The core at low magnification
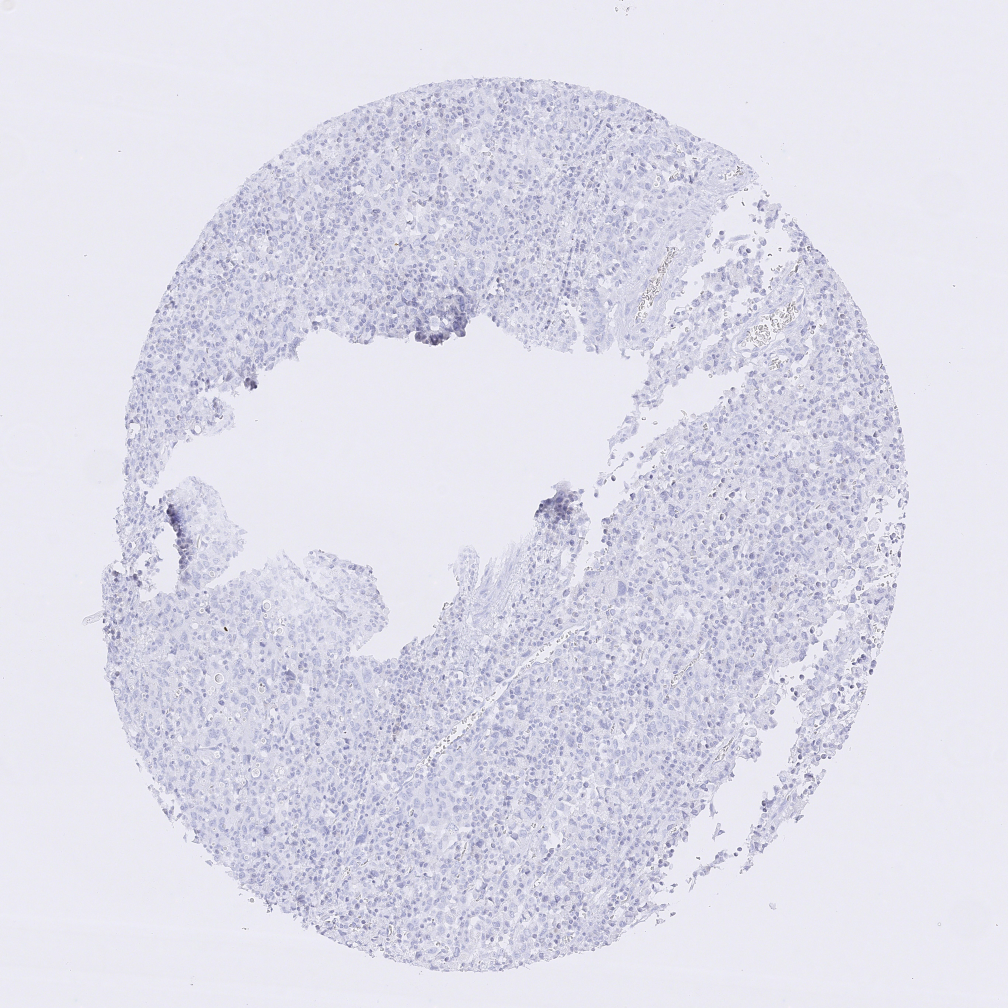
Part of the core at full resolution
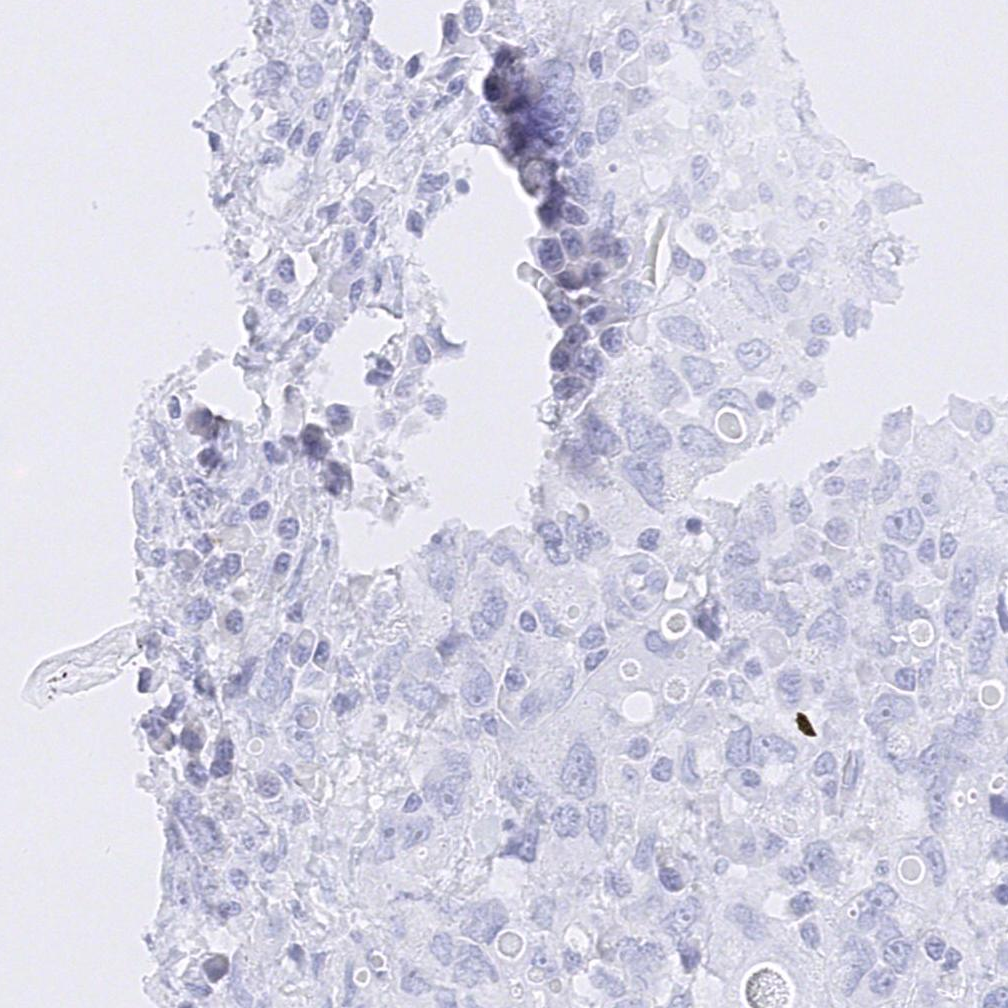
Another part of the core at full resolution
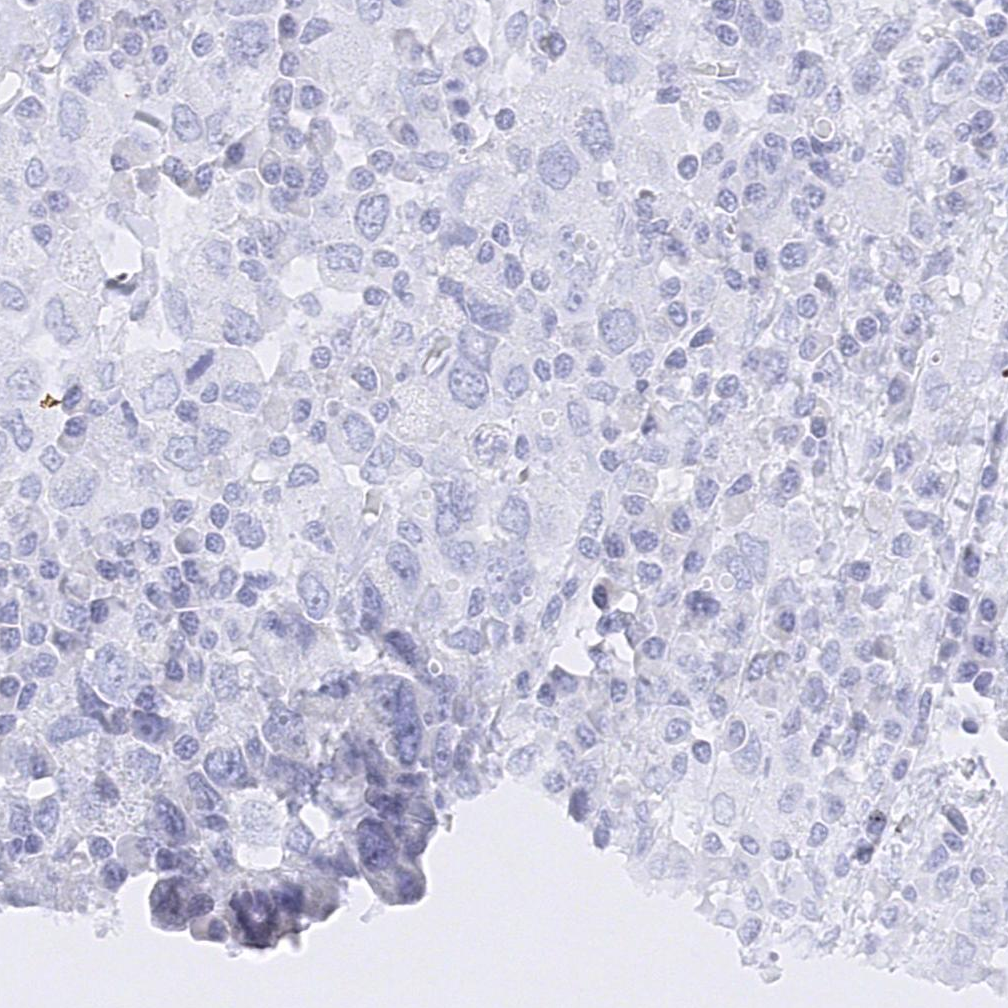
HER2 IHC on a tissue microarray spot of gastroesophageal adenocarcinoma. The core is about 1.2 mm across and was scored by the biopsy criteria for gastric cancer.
HER2 score: 0 (negative).